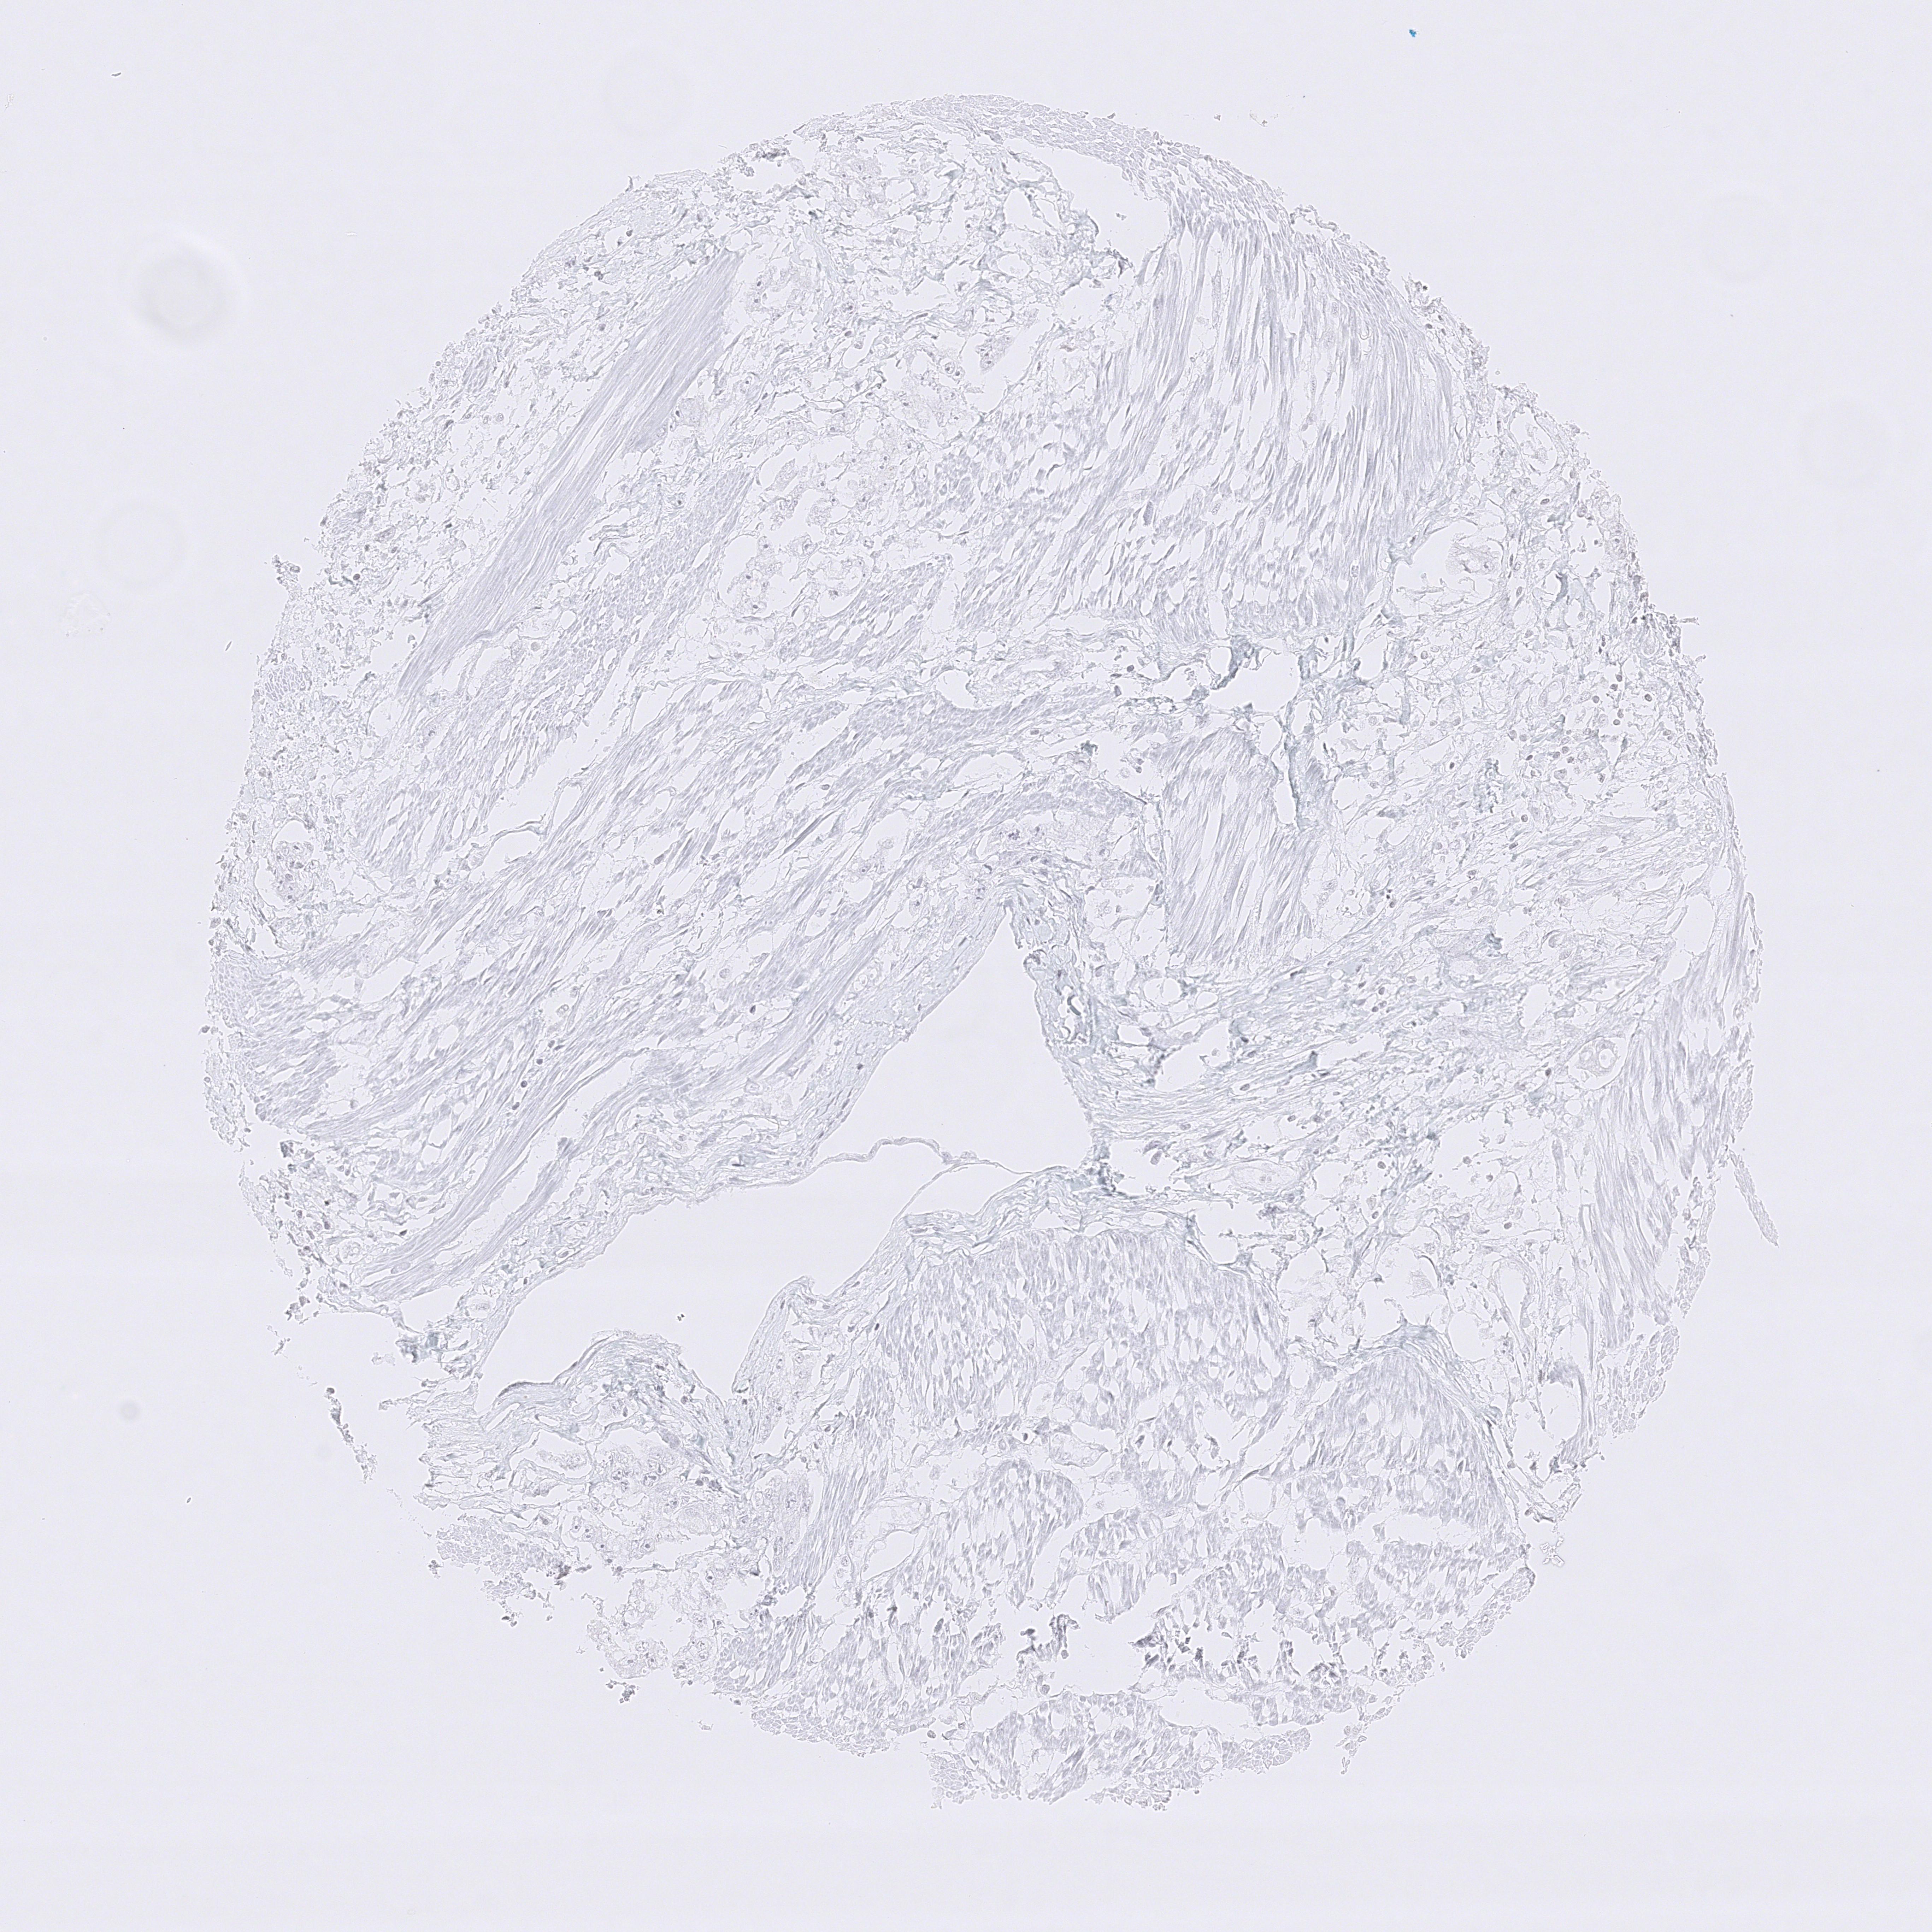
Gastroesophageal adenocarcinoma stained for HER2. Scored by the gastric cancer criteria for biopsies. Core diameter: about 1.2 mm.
IHC score: 0, negative. This score means no group of 5 or more tumor cells with membrane staining.